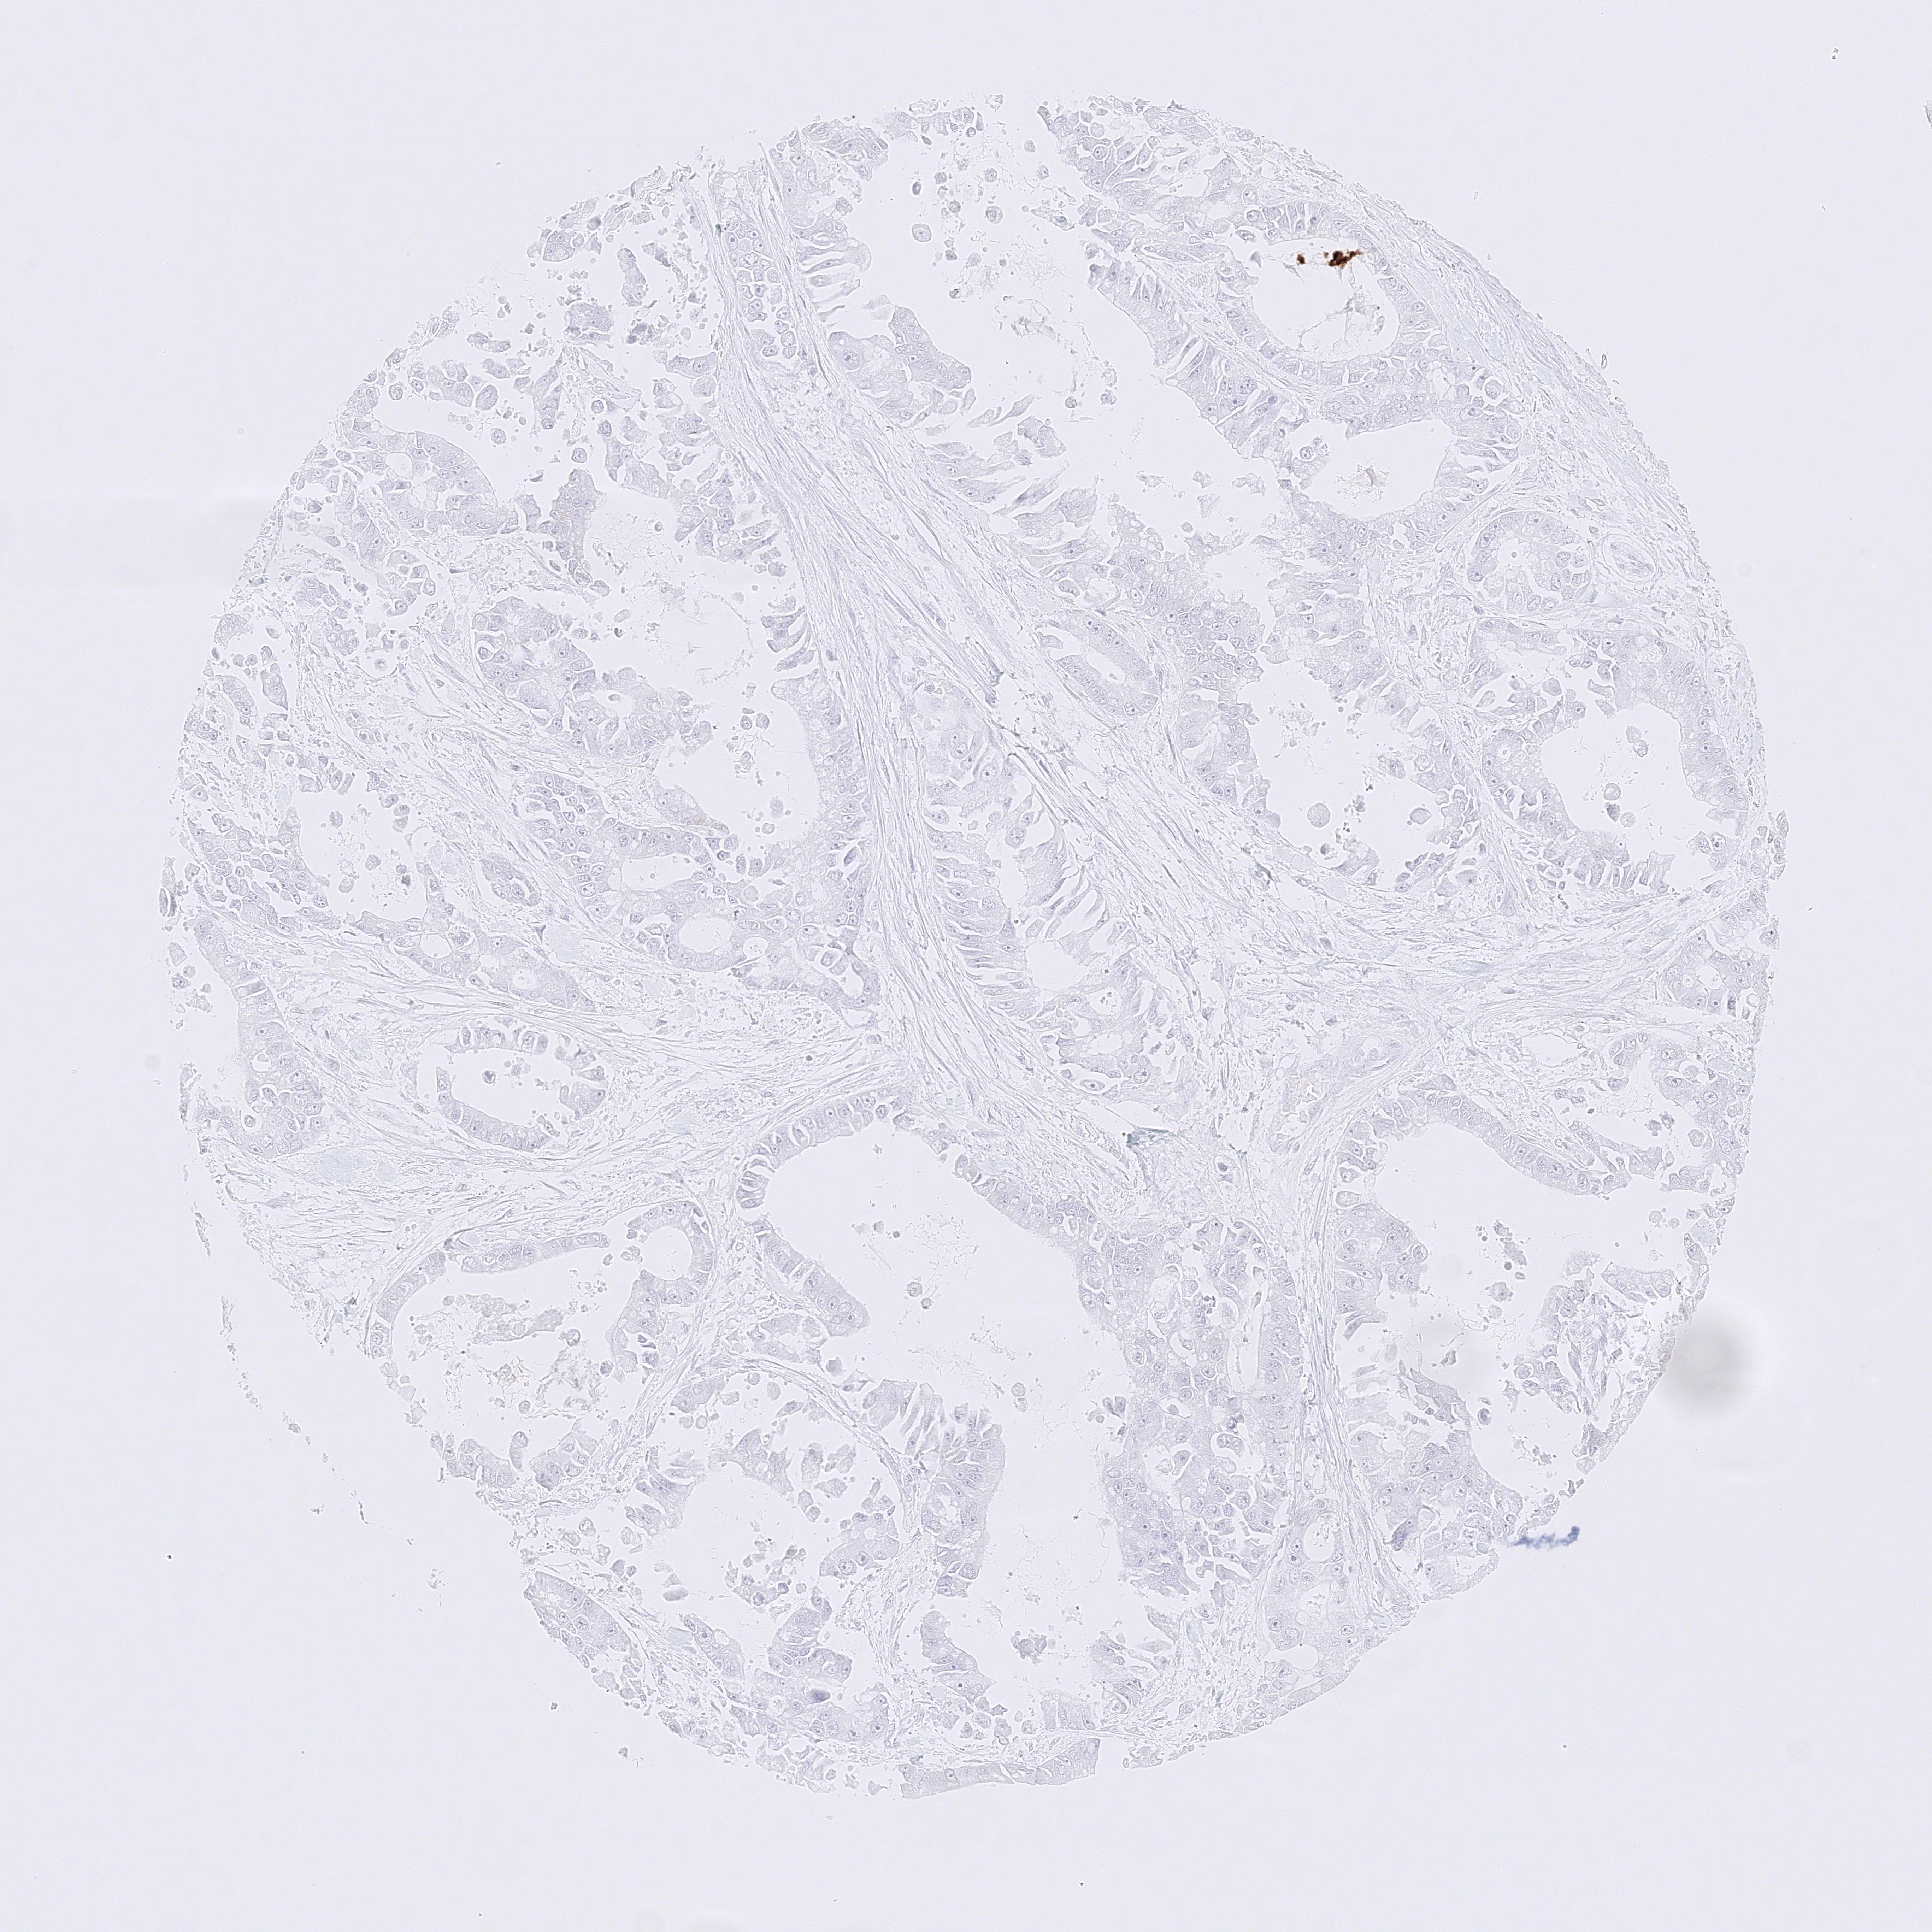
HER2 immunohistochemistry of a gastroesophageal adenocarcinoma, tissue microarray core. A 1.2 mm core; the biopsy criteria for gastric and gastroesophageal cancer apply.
{"her2_ihc_score": "0", "interpretation": "negative"}